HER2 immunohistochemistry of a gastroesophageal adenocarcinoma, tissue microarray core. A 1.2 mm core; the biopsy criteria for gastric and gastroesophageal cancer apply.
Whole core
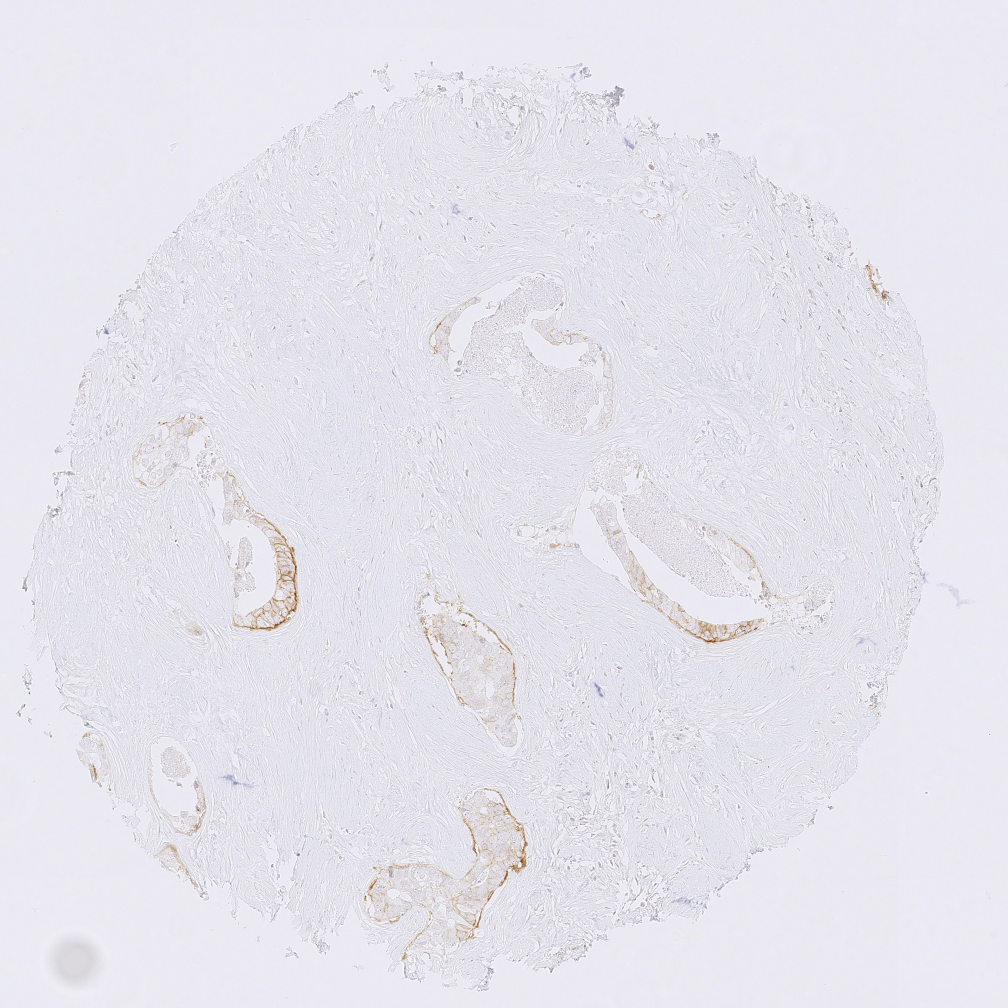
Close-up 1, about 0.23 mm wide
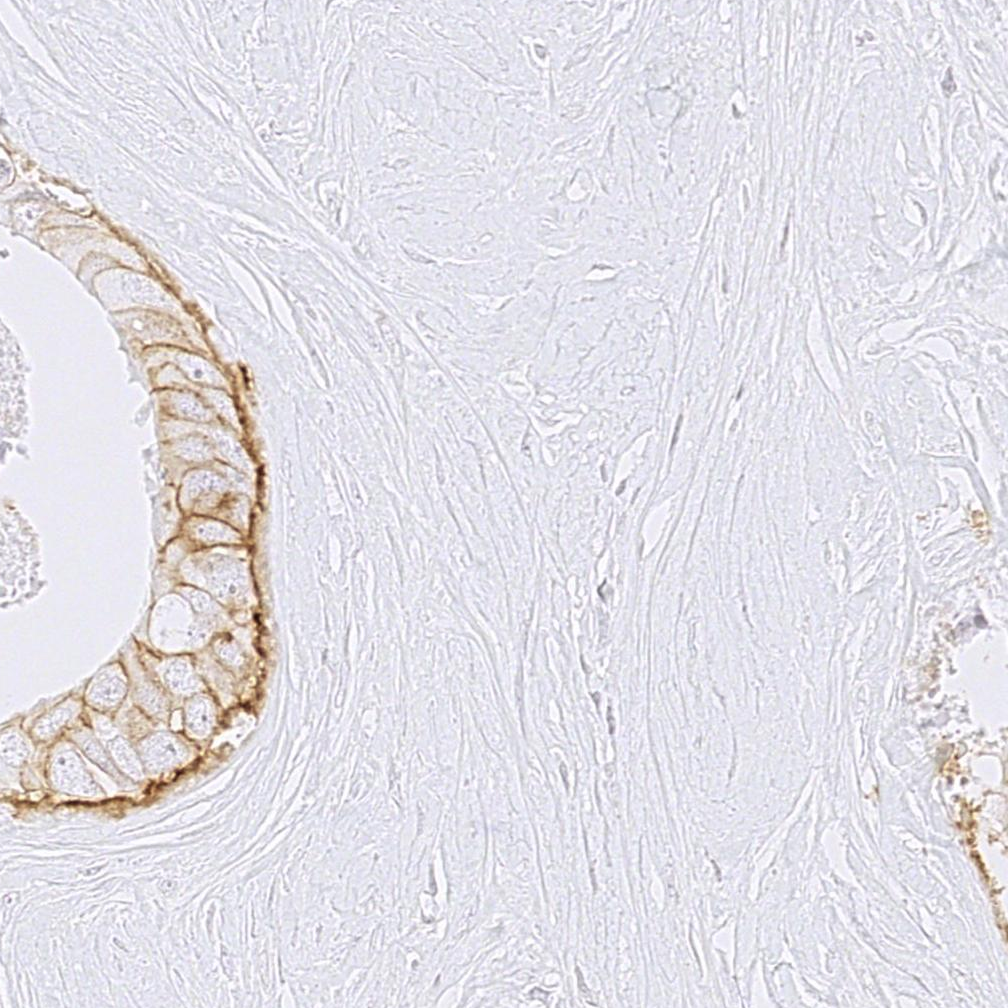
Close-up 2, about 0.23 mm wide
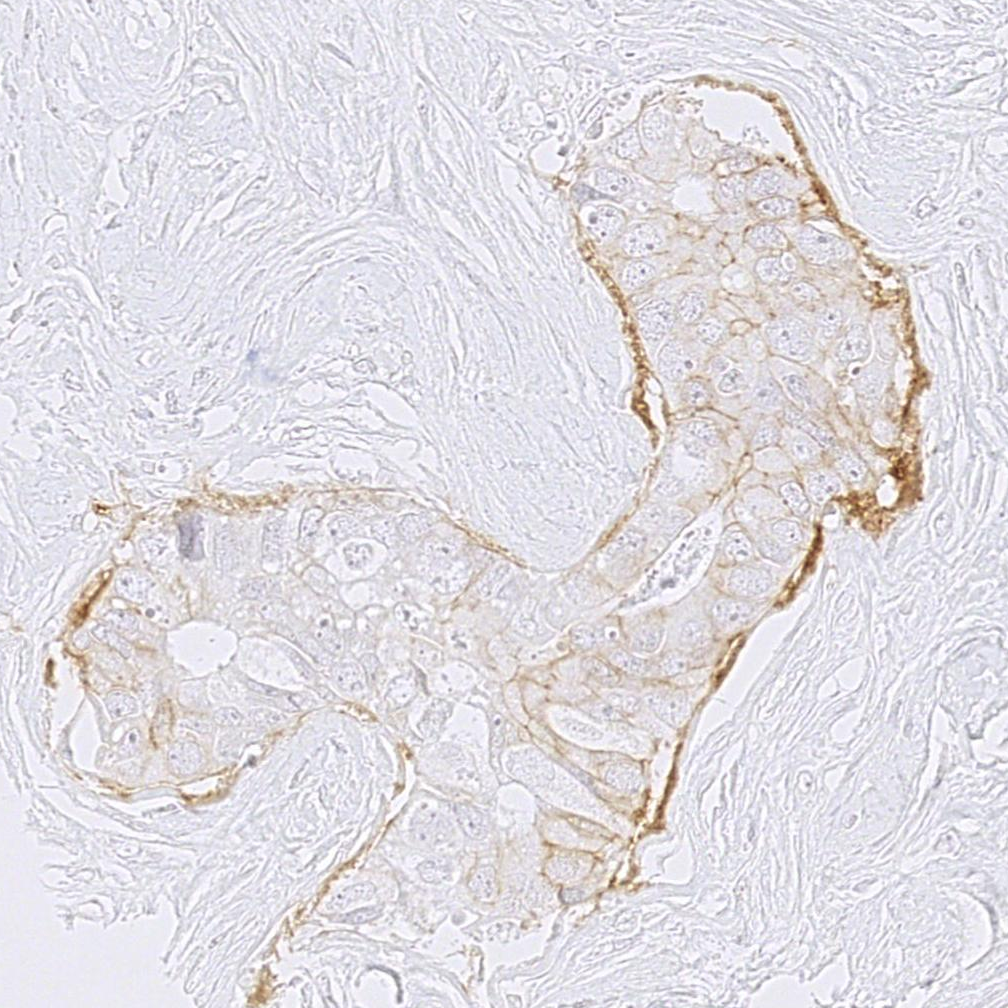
HER2 IHC score: 2+
Interpretation: equivocal
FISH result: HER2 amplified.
The final HER2 status is positive.